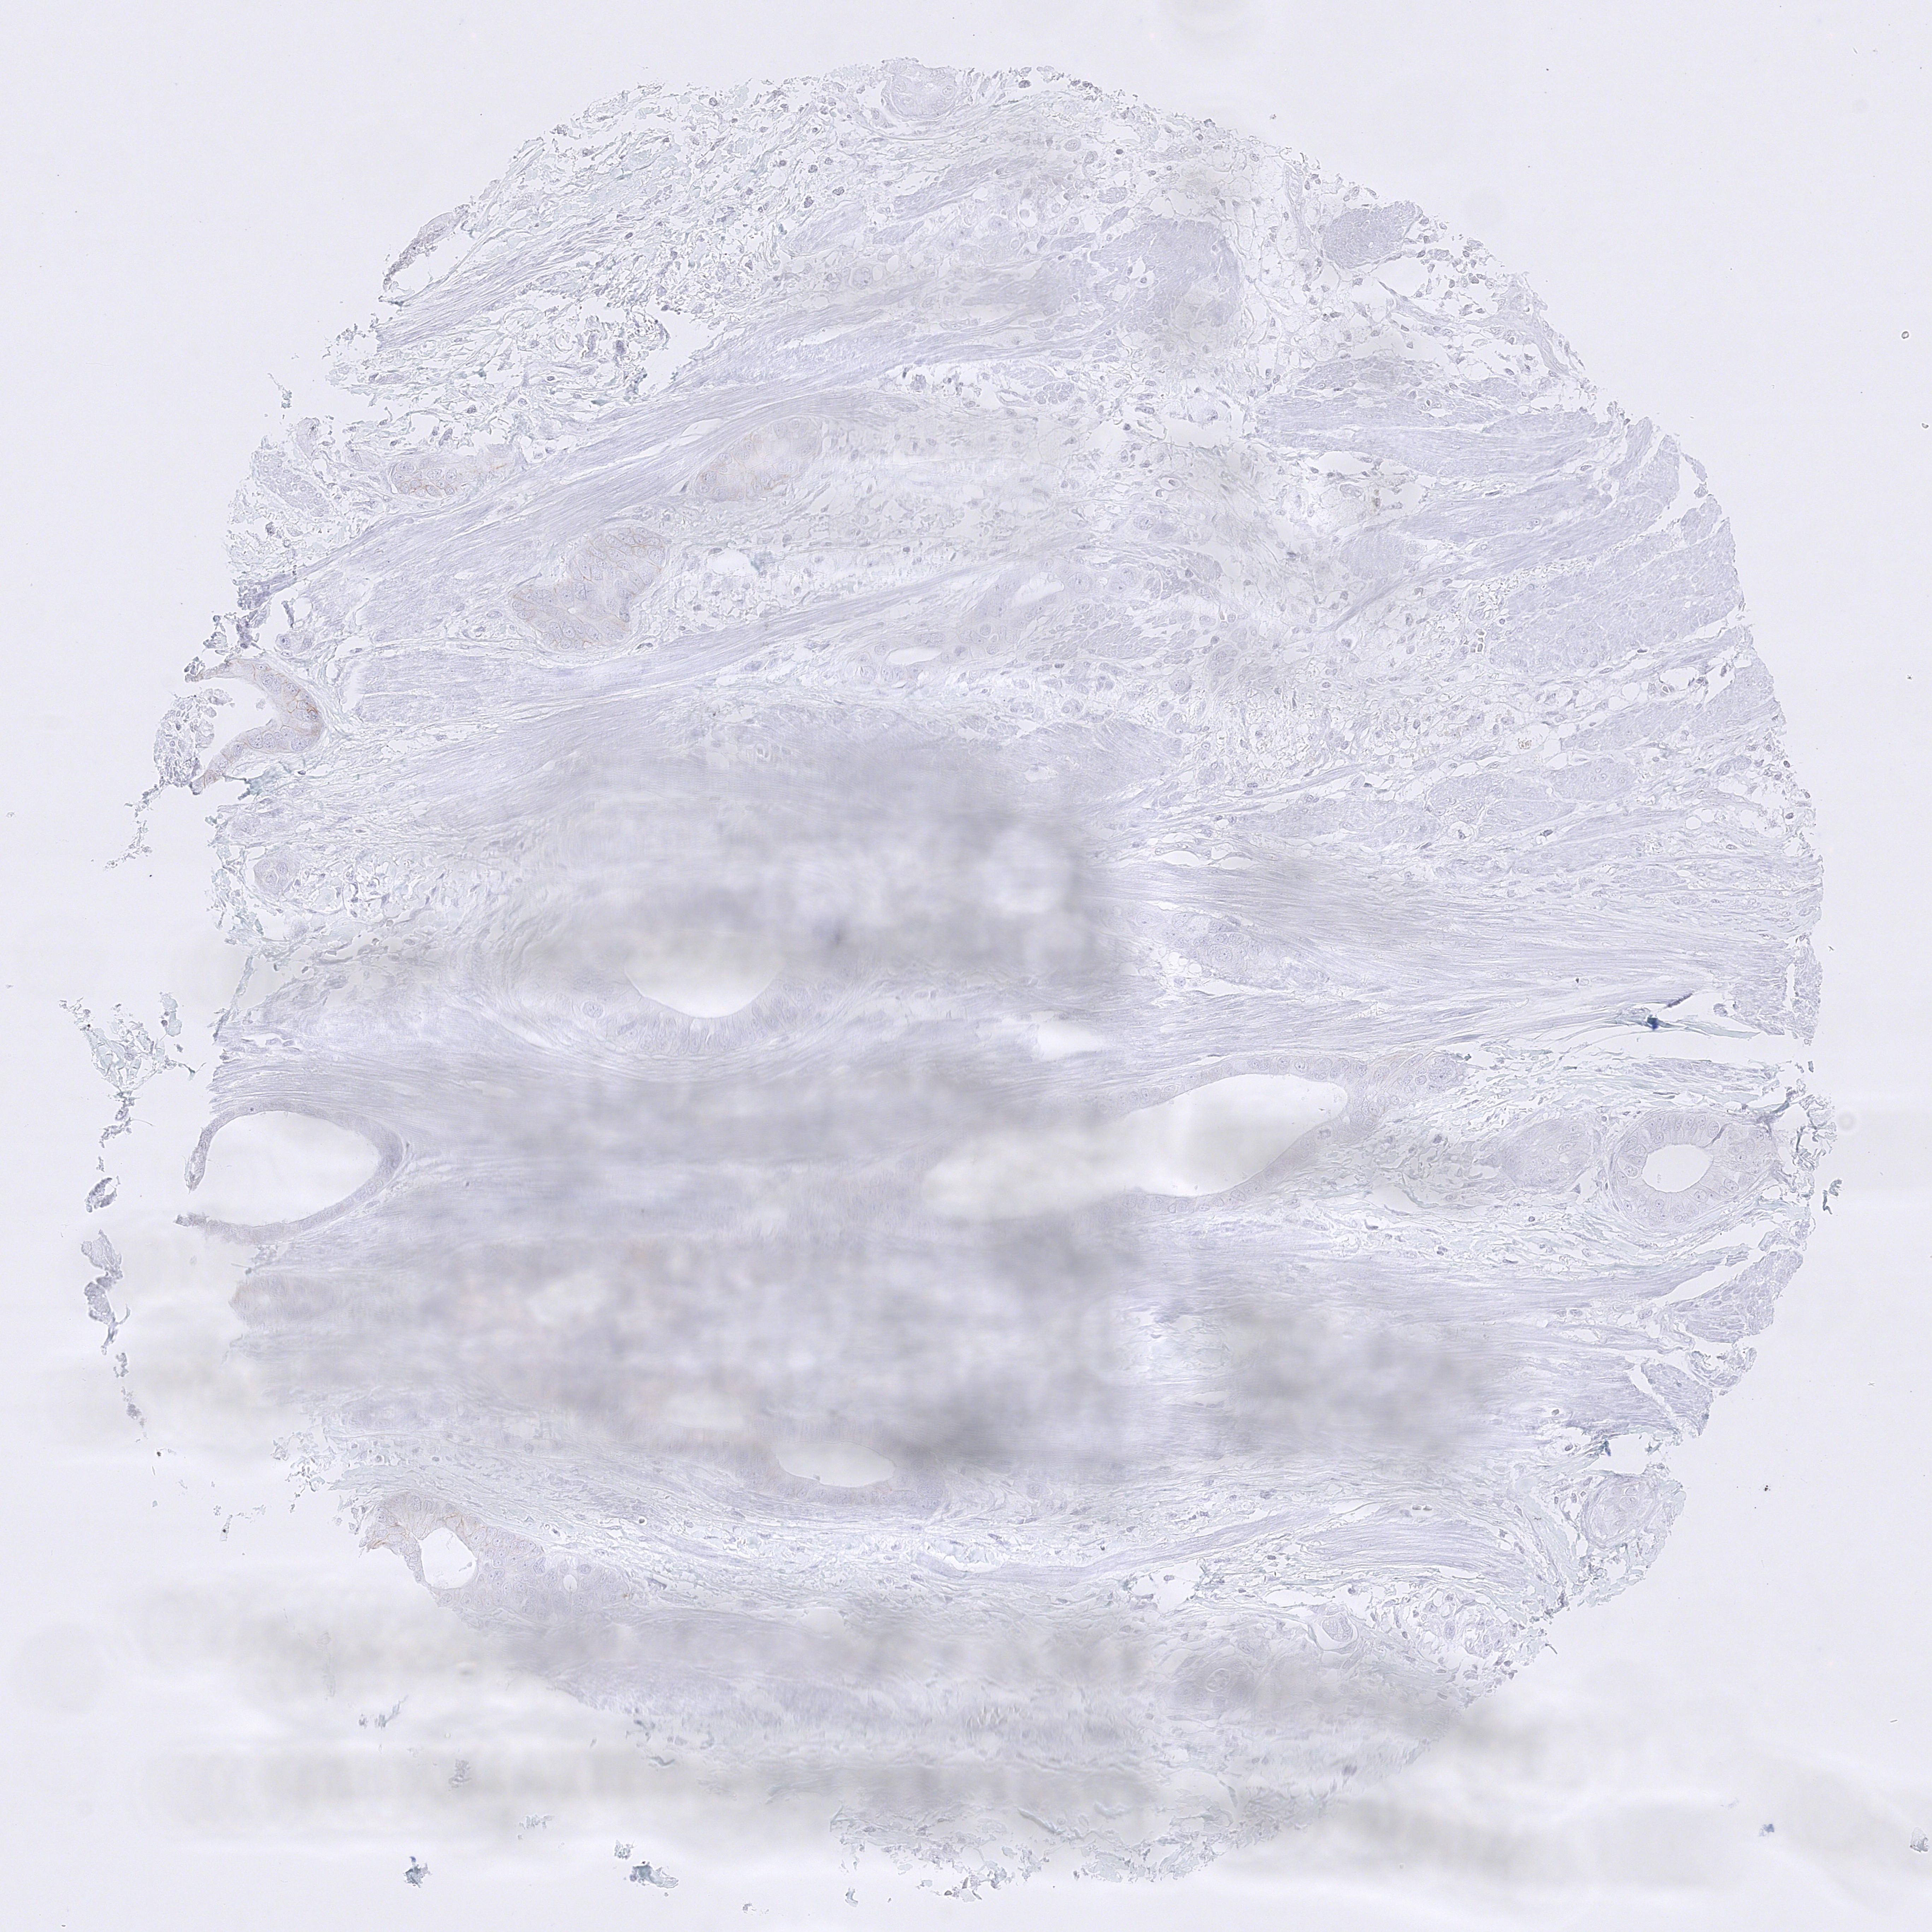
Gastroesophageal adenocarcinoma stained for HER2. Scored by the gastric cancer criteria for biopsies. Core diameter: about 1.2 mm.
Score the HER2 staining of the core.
HER2 IHC score: 0 (negative).